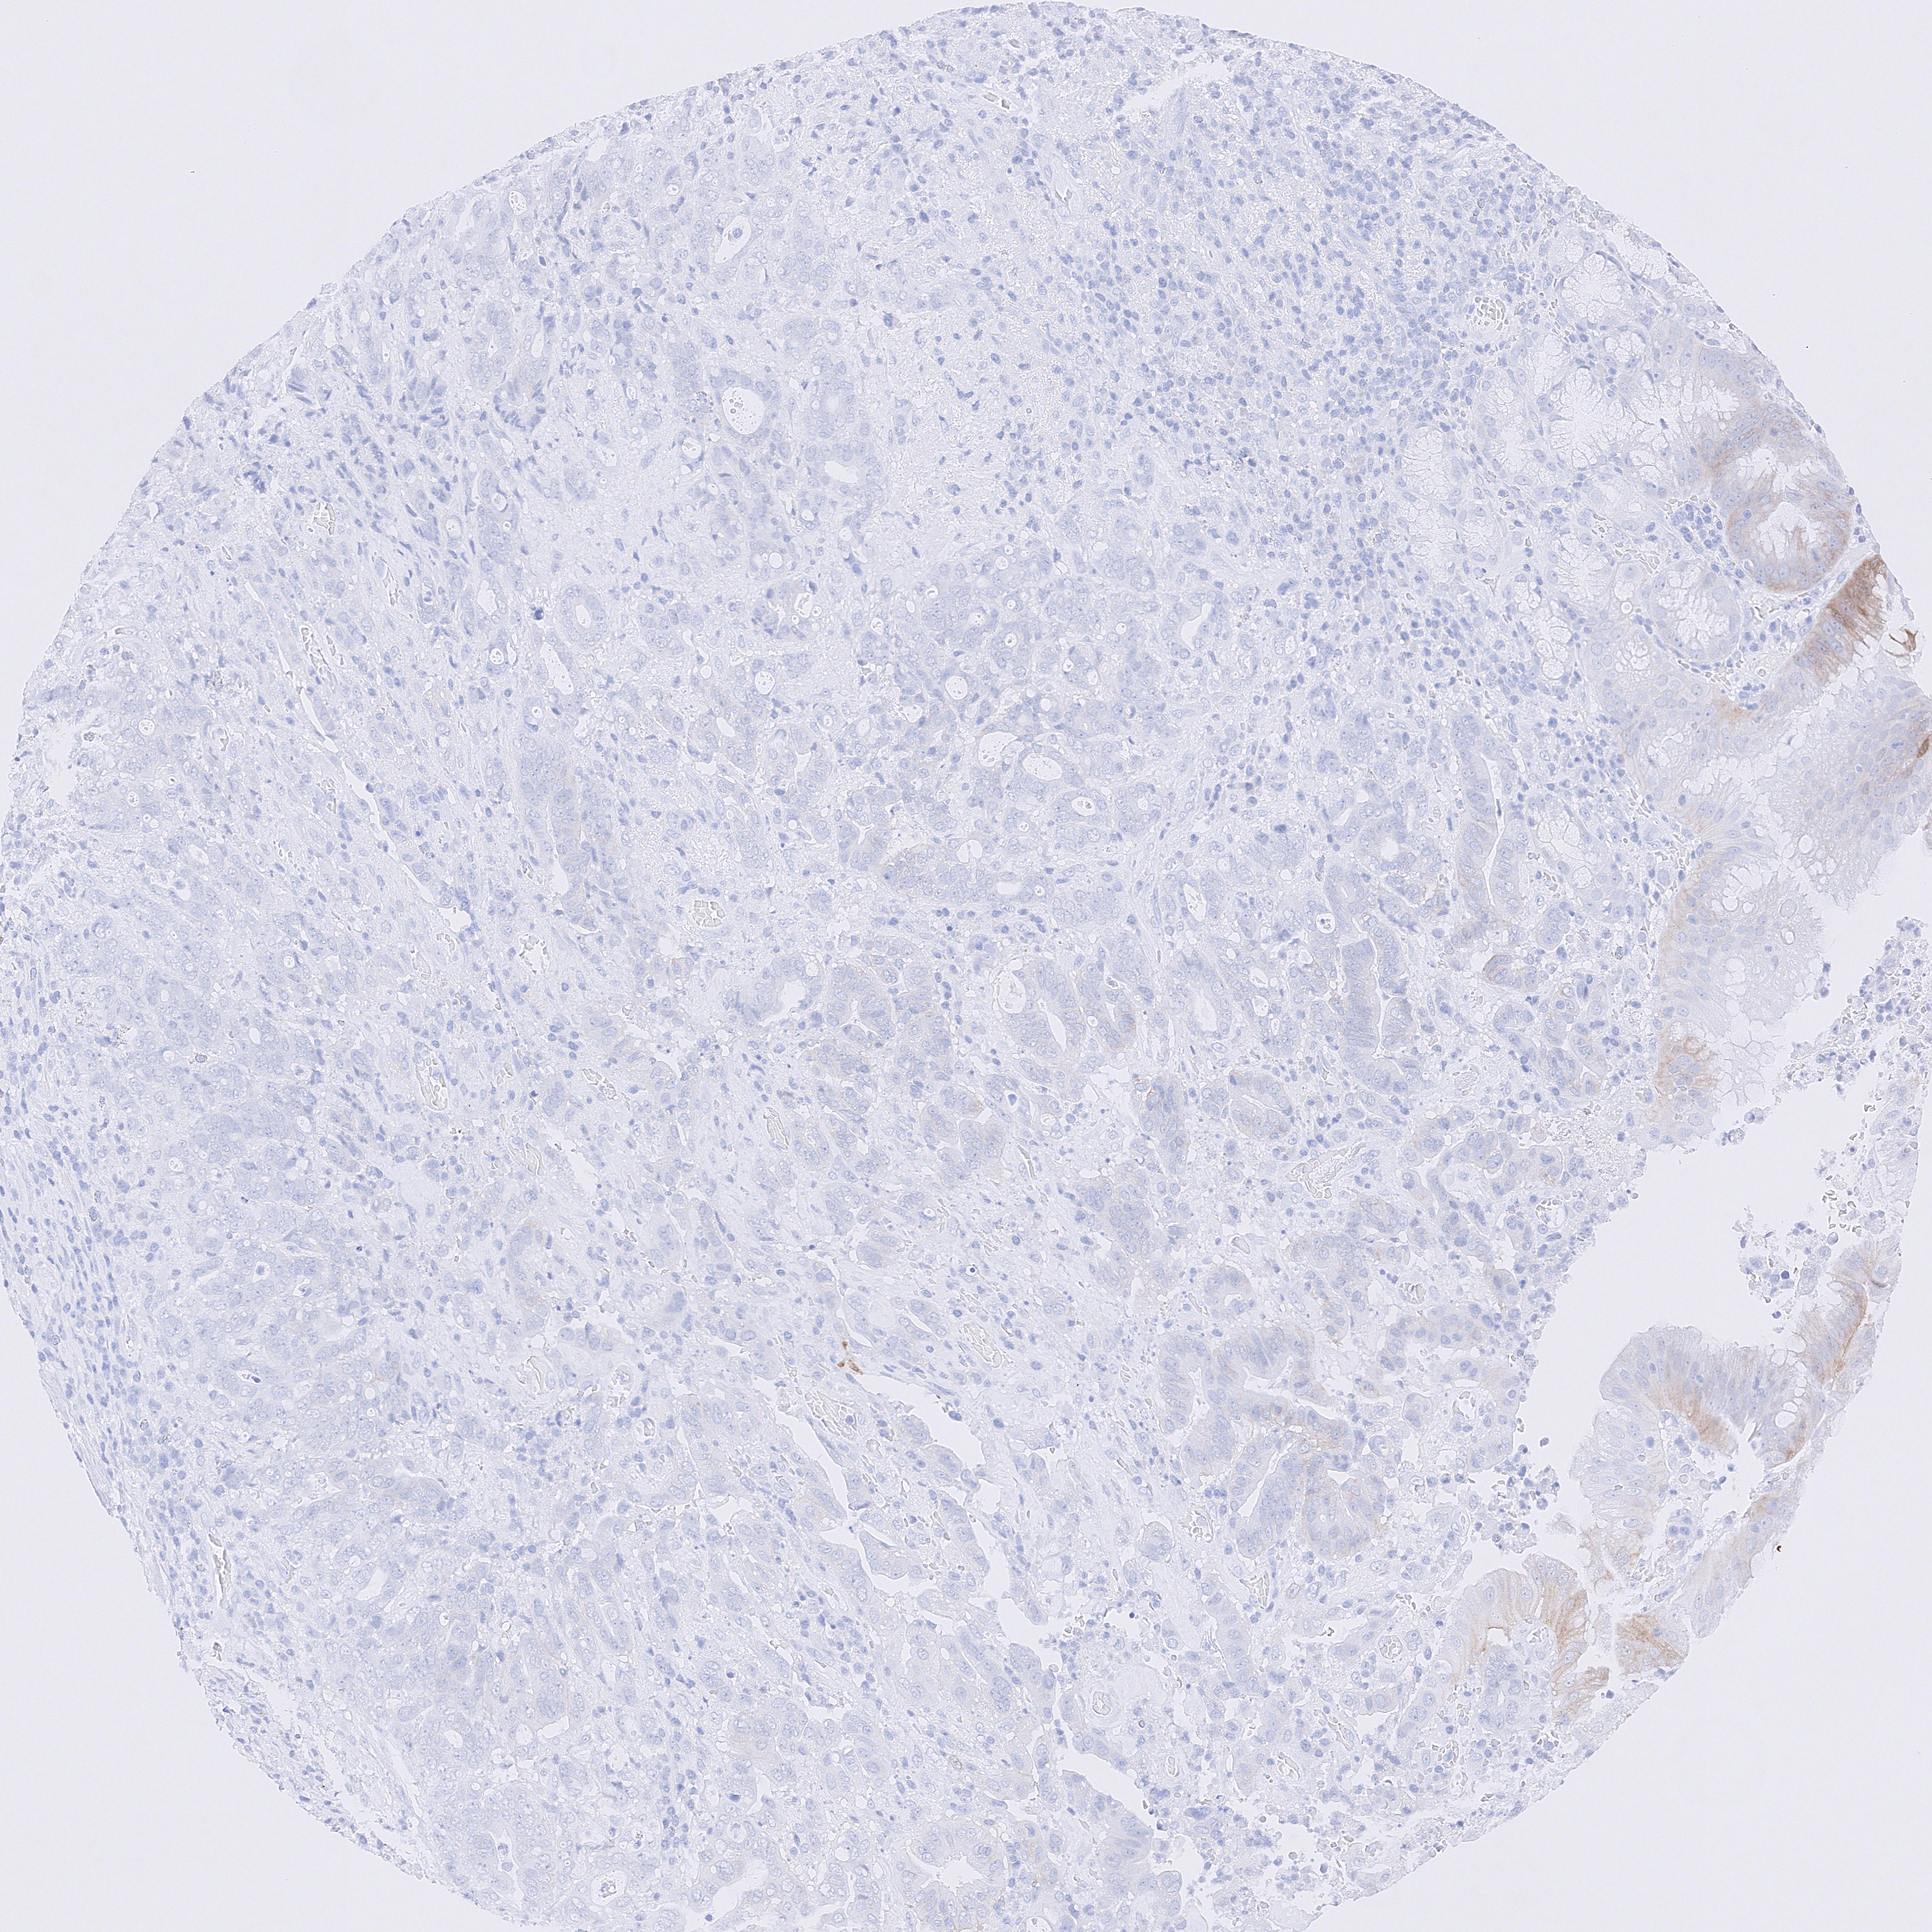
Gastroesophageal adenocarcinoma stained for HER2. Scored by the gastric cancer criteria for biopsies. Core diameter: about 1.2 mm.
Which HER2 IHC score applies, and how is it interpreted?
Score 0, which is negative.